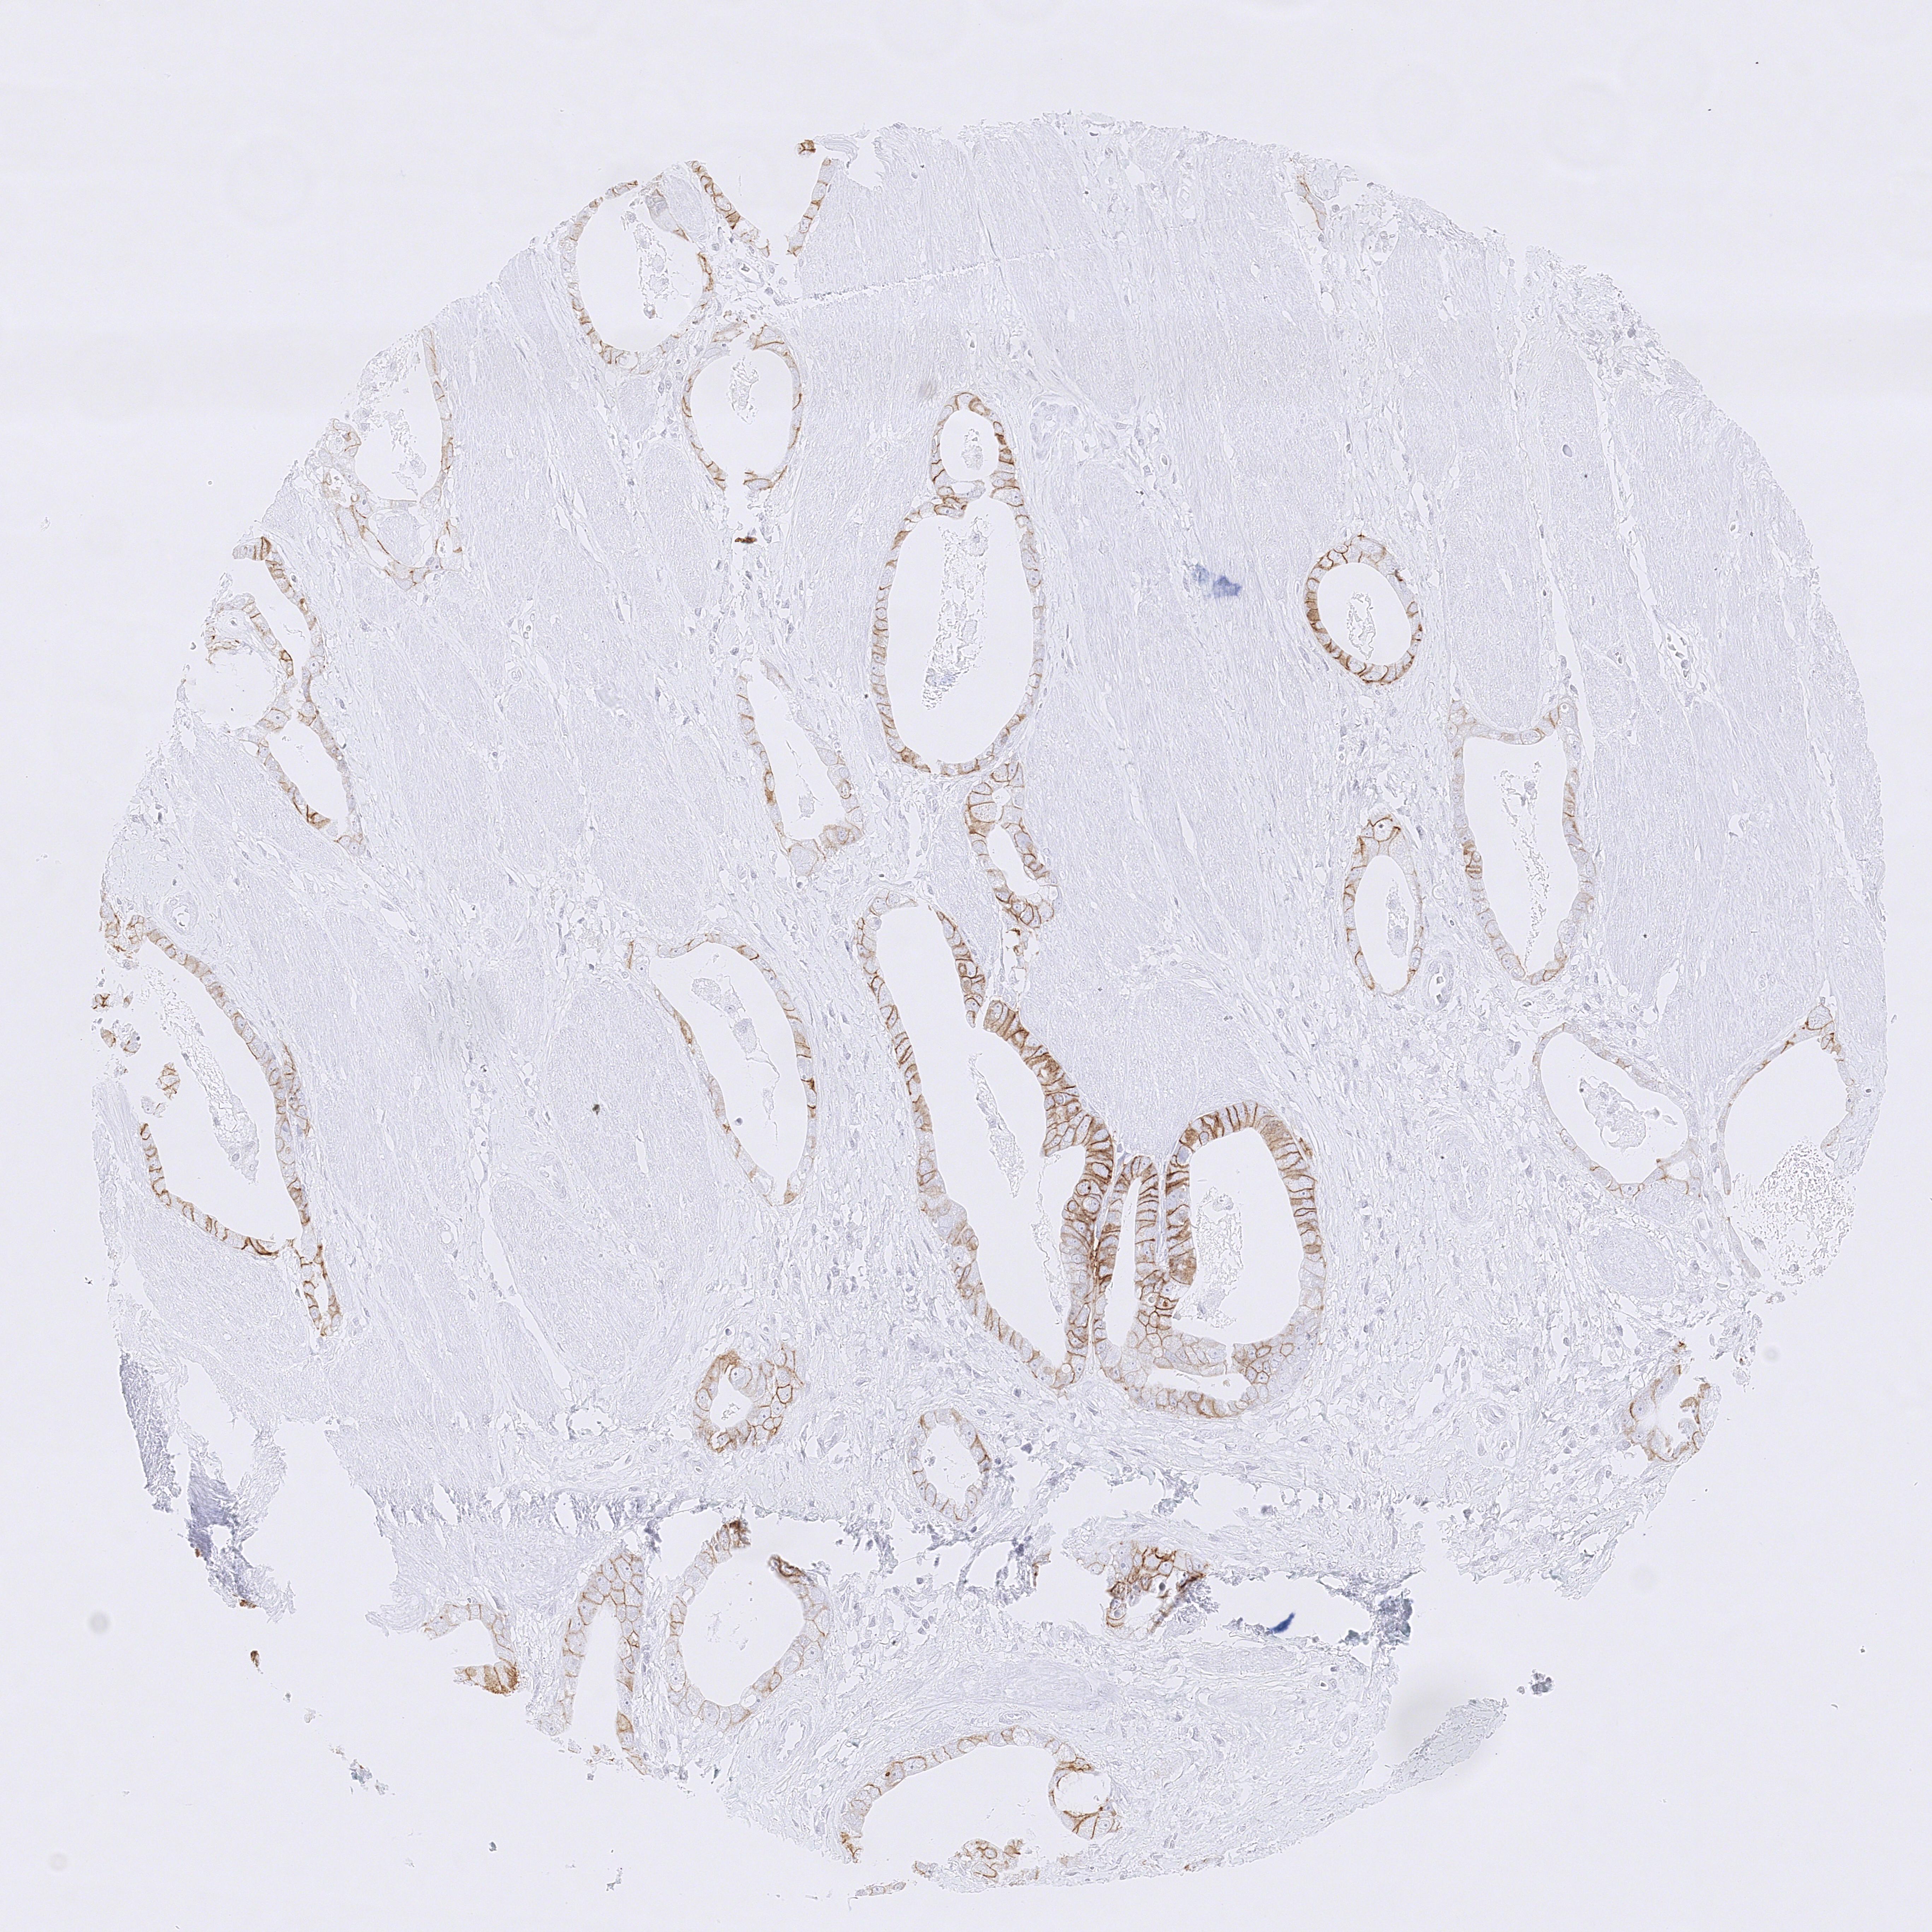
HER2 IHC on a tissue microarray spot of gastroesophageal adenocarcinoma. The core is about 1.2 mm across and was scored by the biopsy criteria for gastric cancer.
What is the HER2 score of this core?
Positive for HER2 by immunohistochemistry (score 3+).